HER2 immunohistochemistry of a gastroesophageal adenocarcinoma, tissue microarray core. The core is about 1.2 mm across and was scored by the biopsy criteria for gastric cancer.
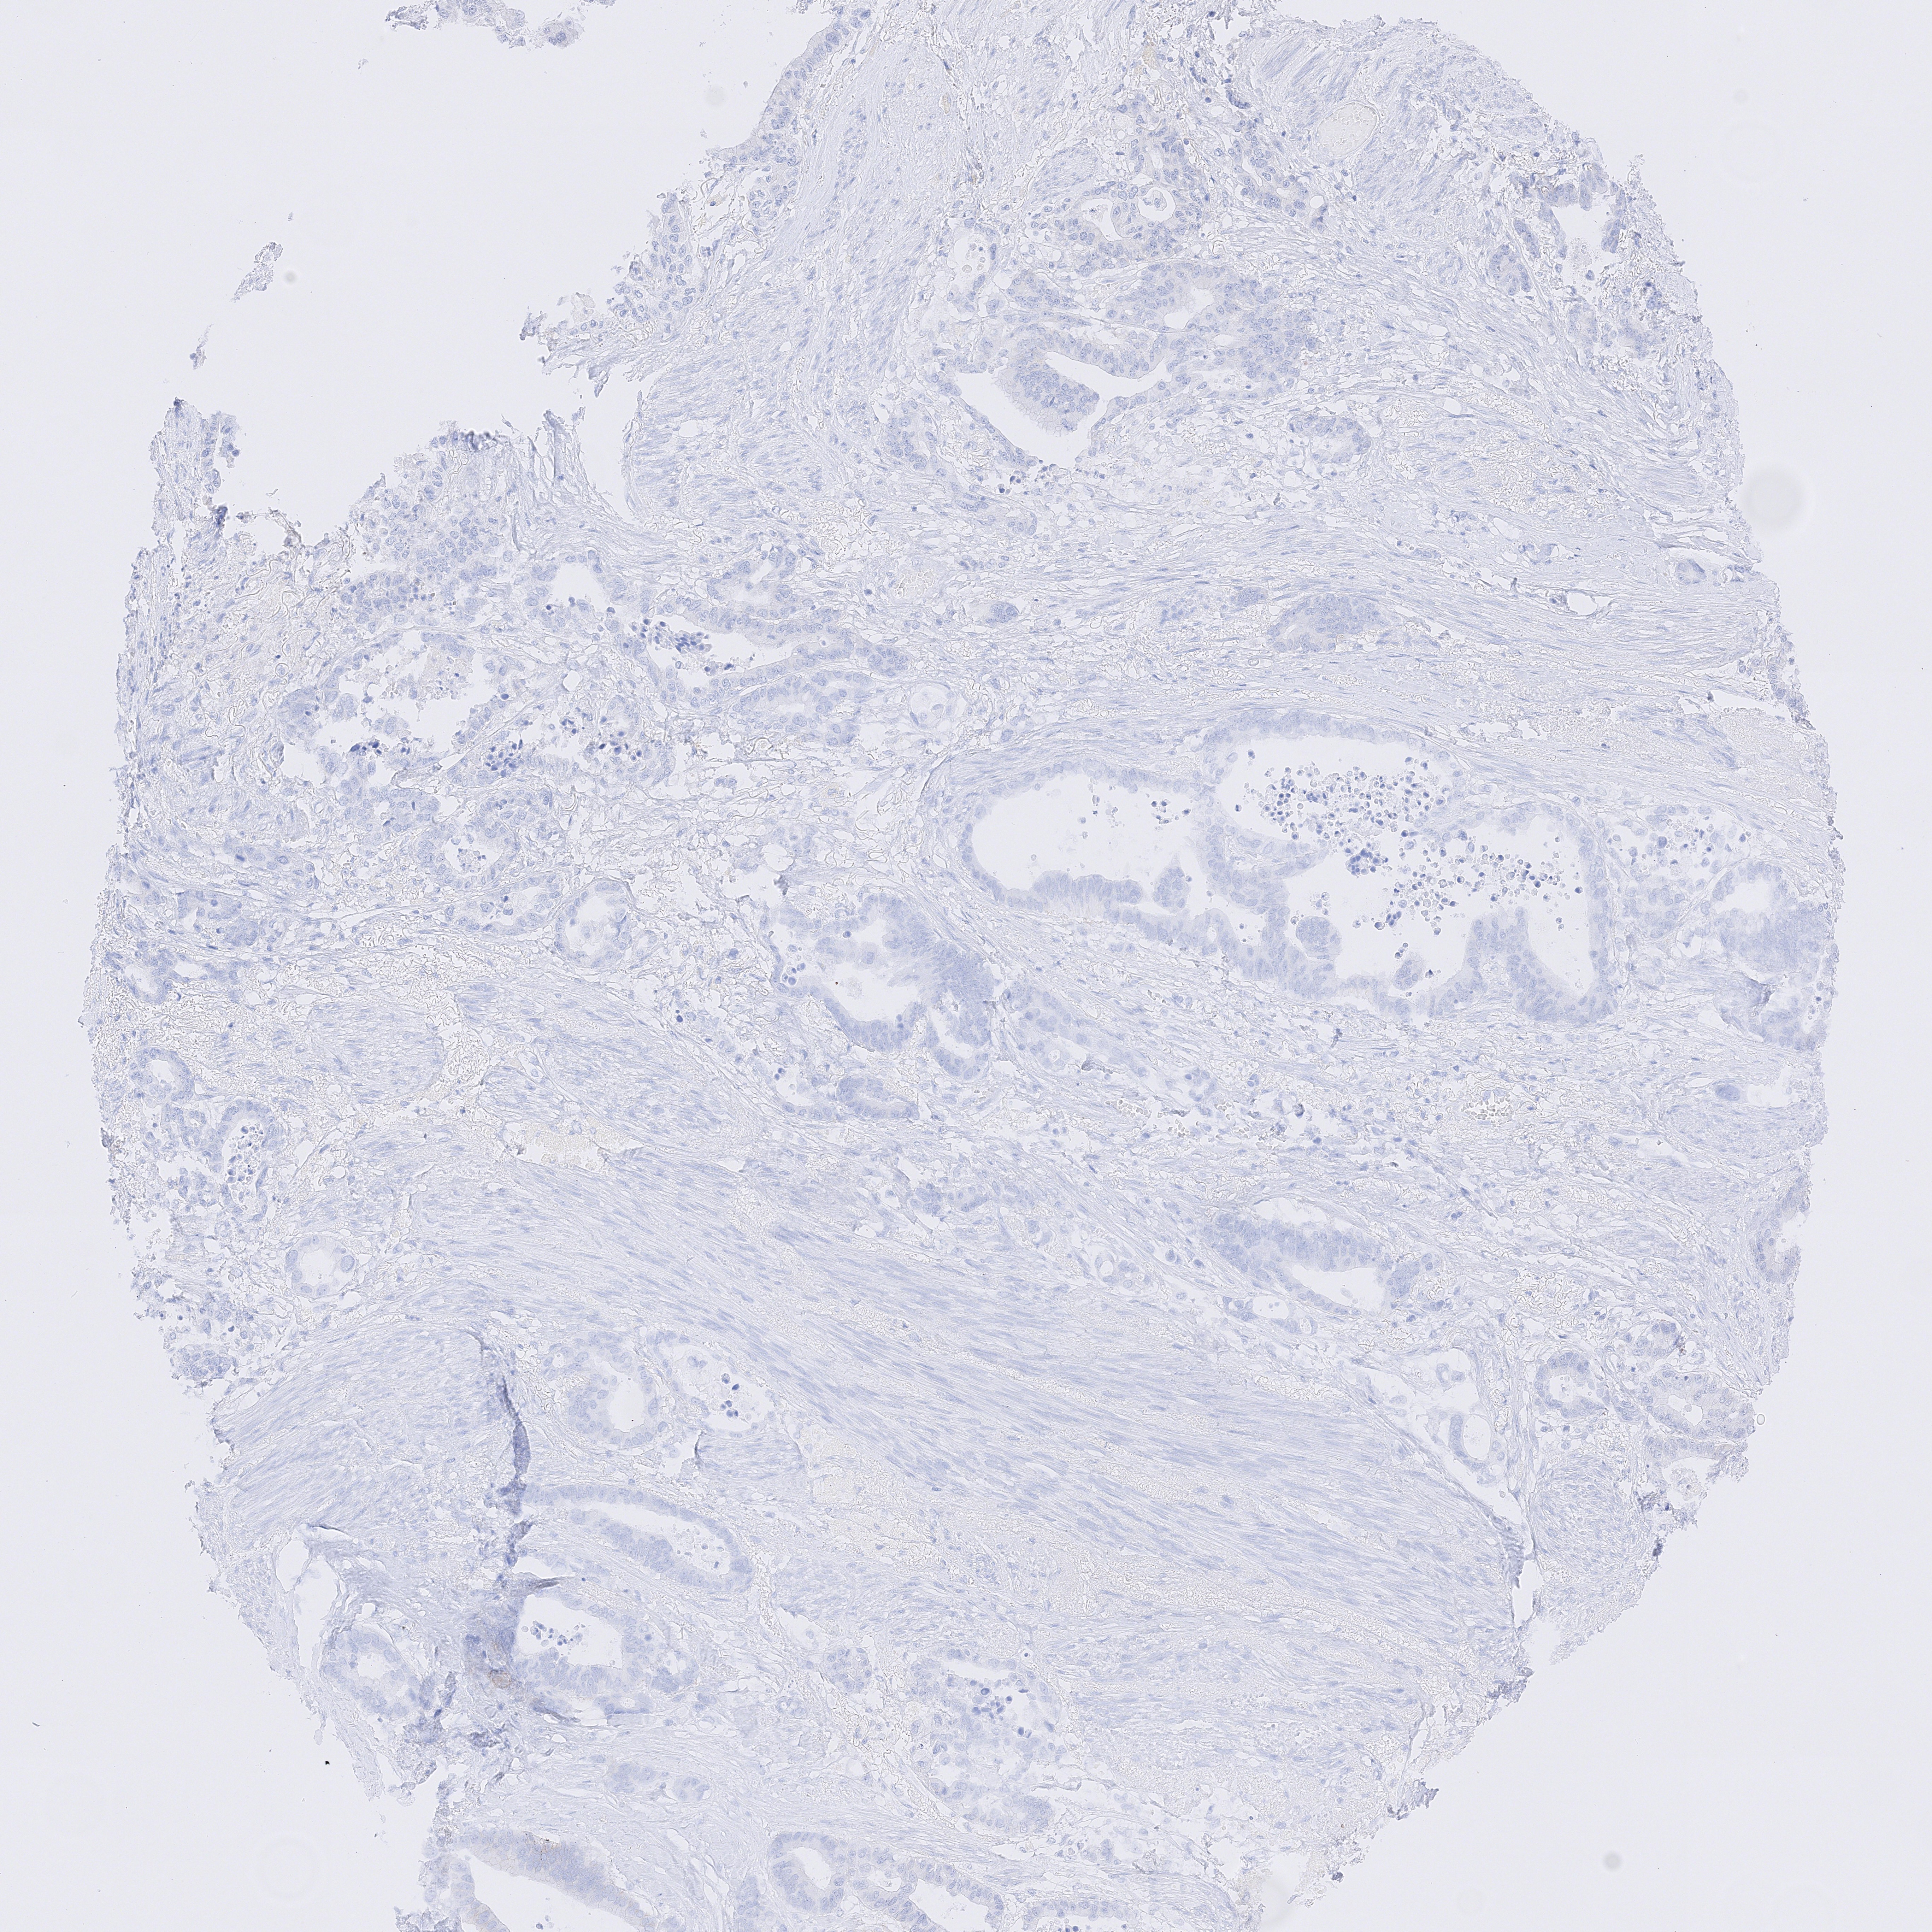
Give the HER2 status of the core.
HER2 status: negative.